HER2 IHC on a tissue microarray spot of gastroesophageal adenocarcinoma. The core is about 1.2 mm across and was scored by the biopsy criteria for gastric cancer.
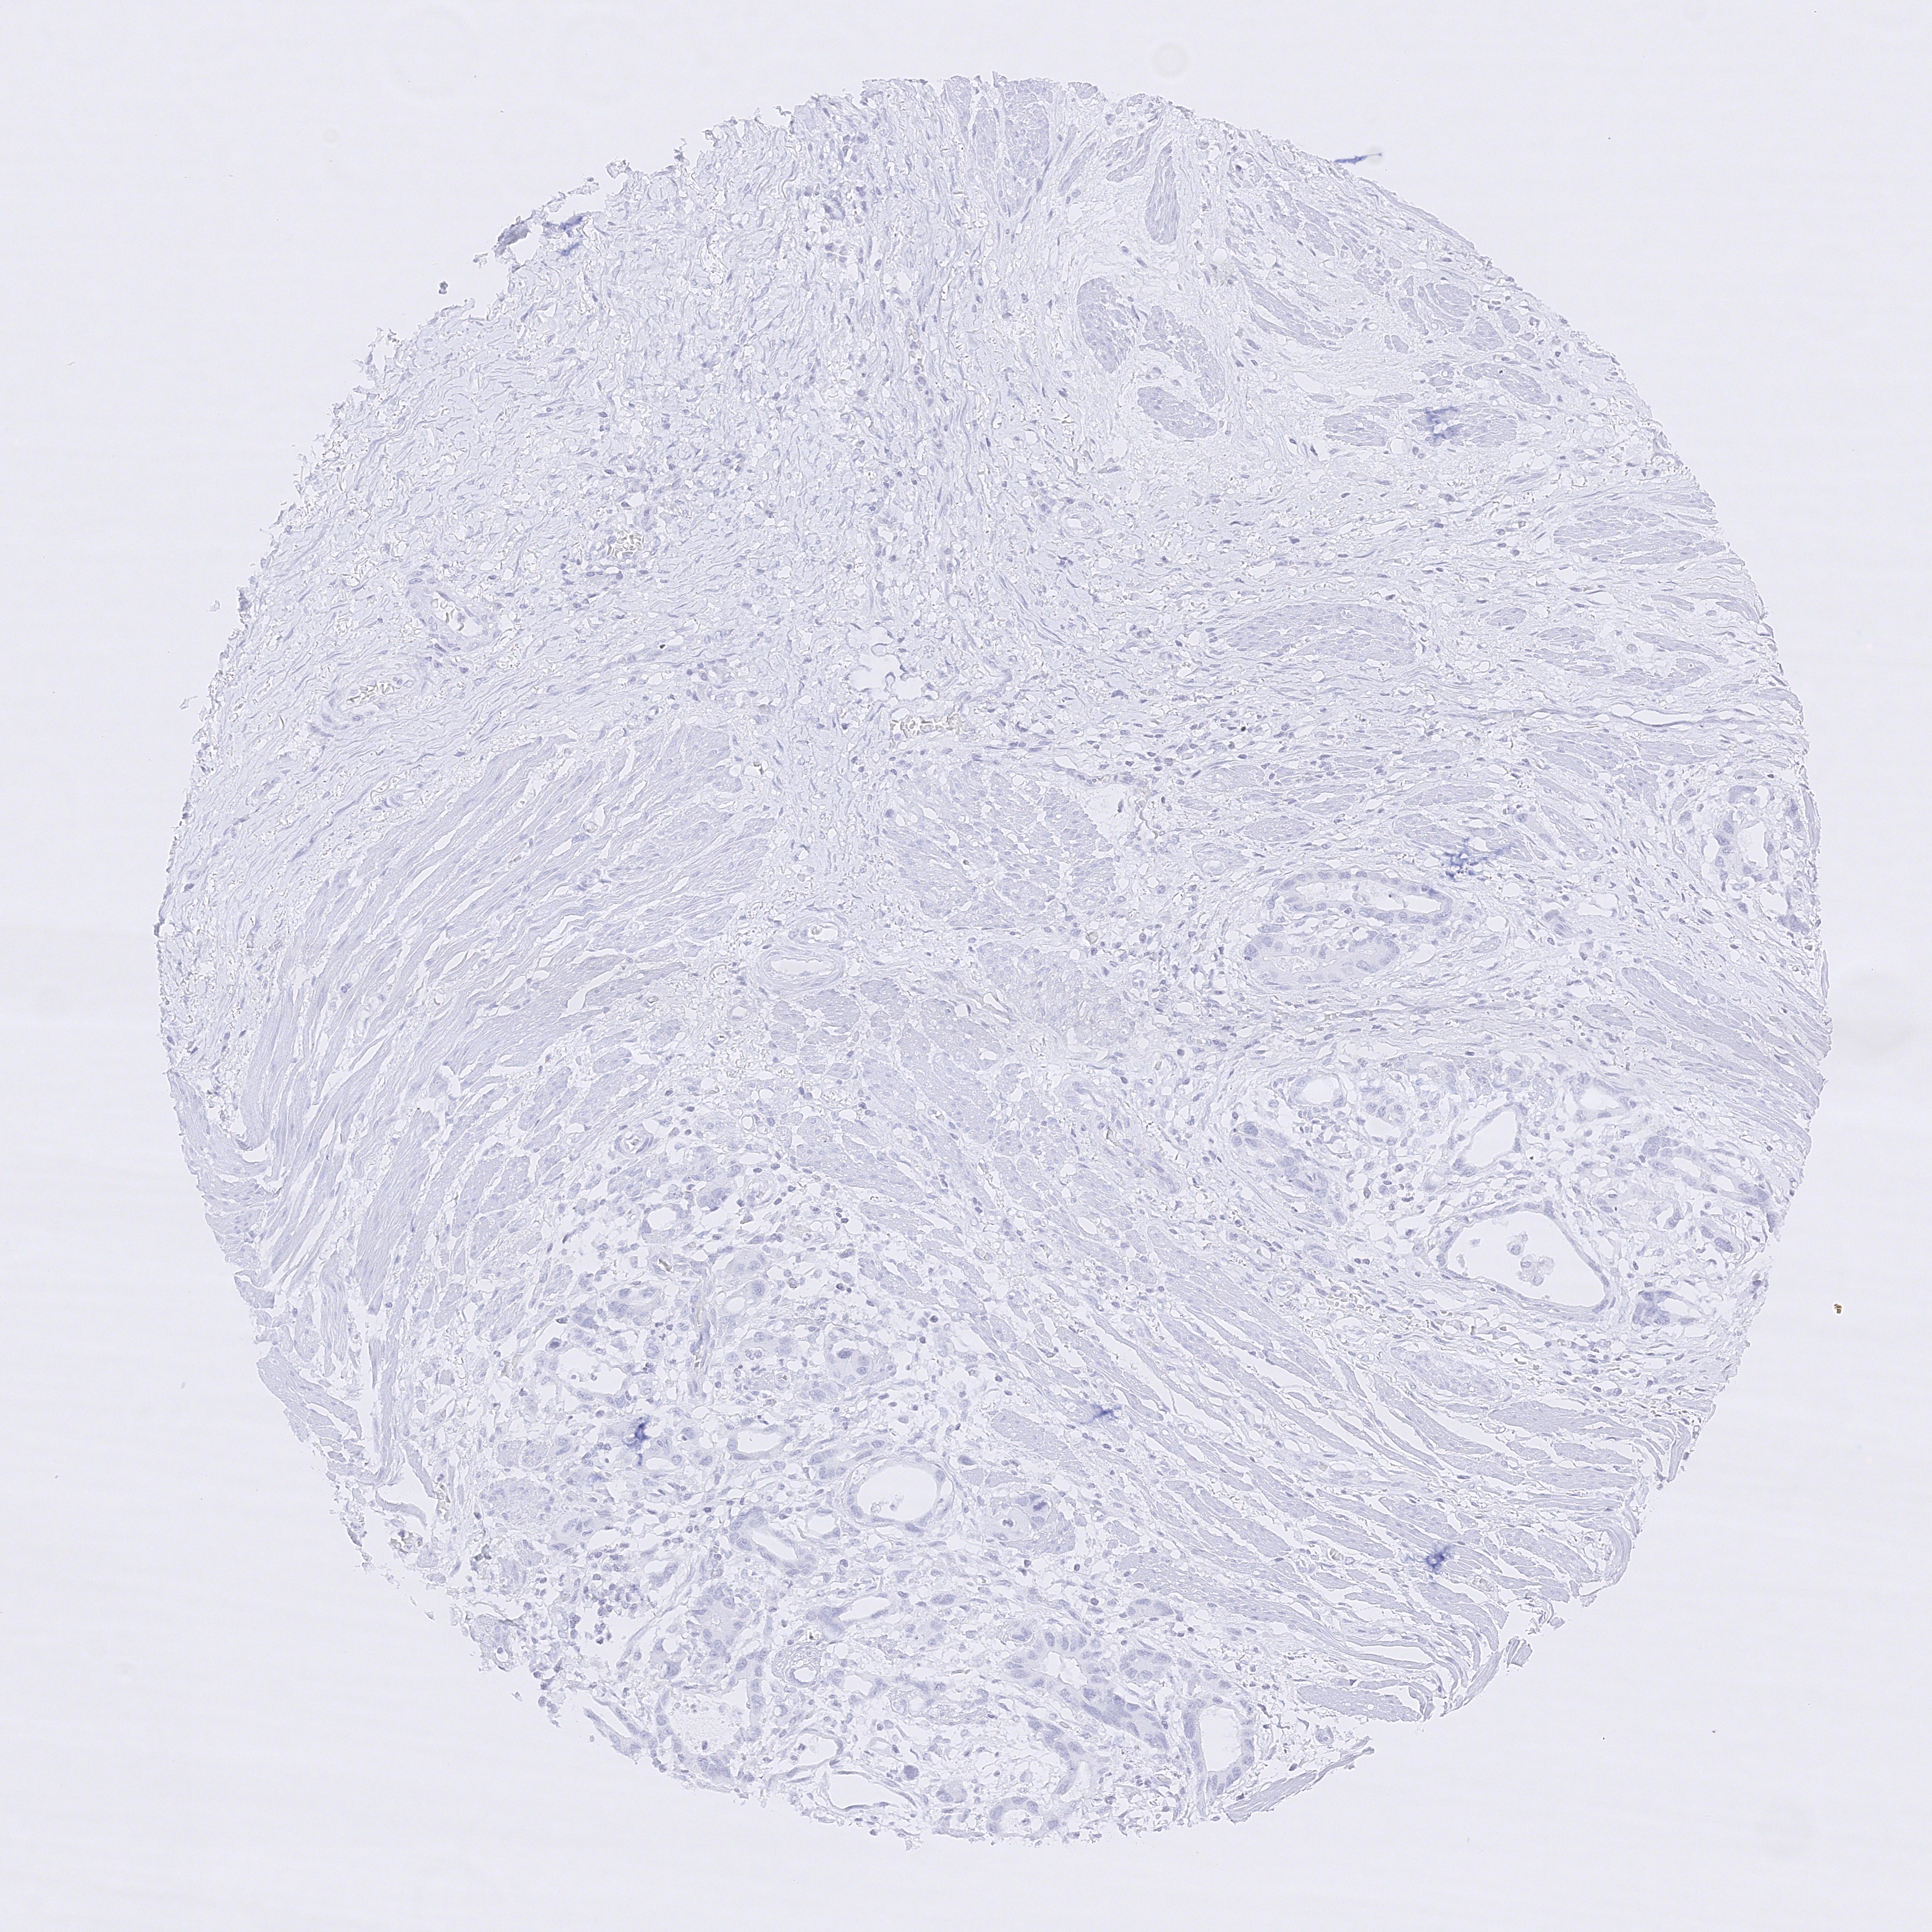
{"her2_score": "0", "interpretation": "negative"}